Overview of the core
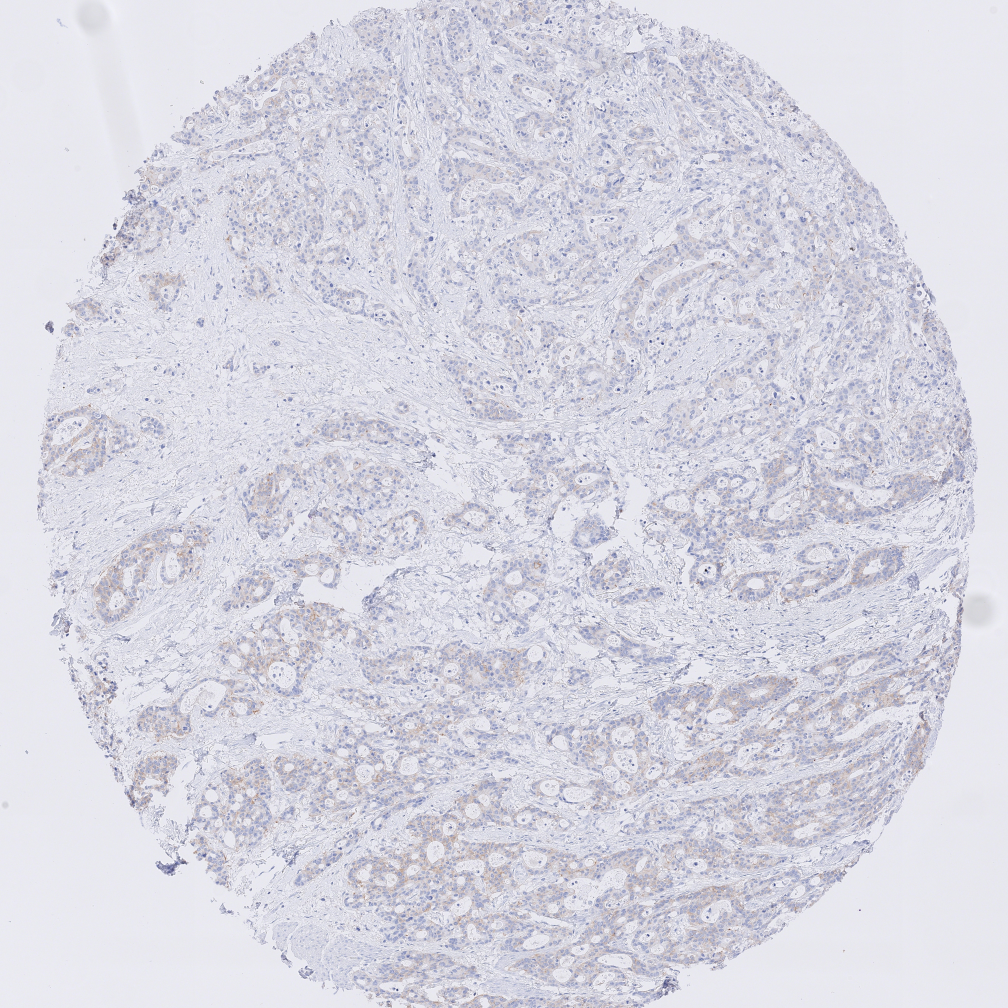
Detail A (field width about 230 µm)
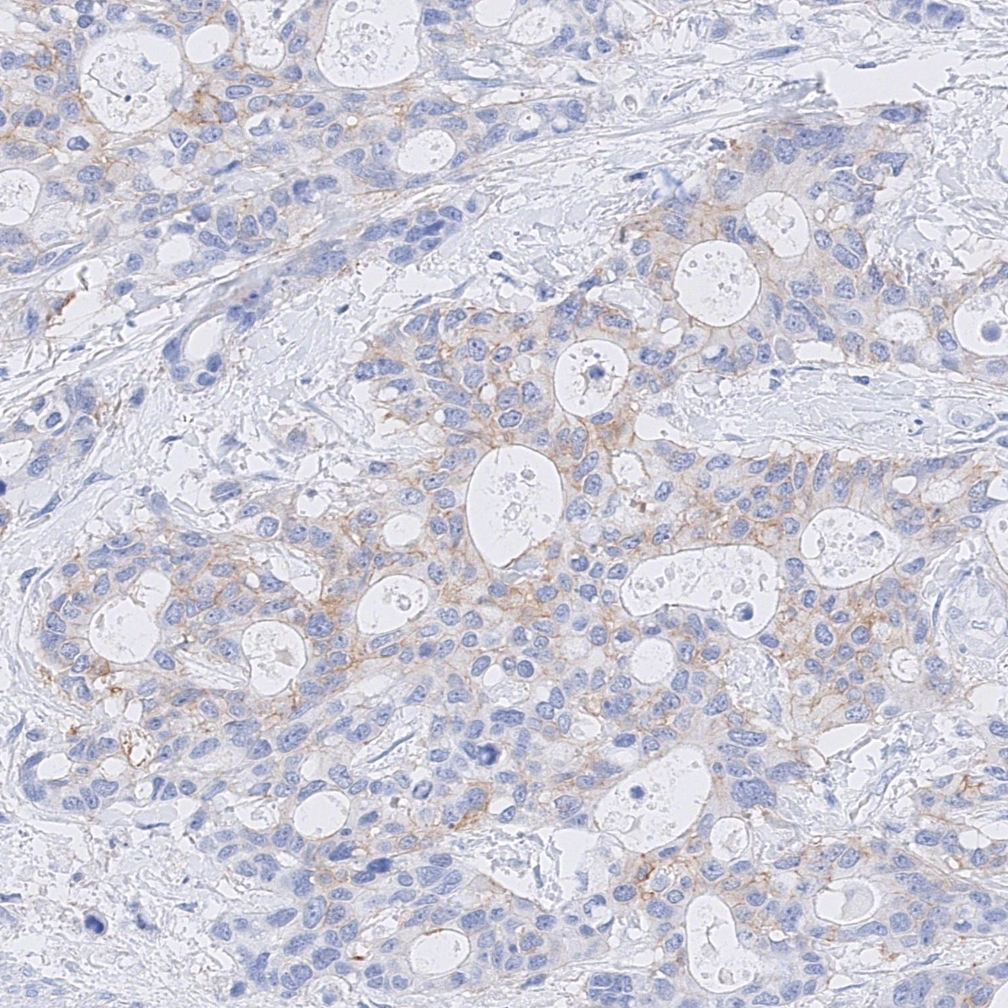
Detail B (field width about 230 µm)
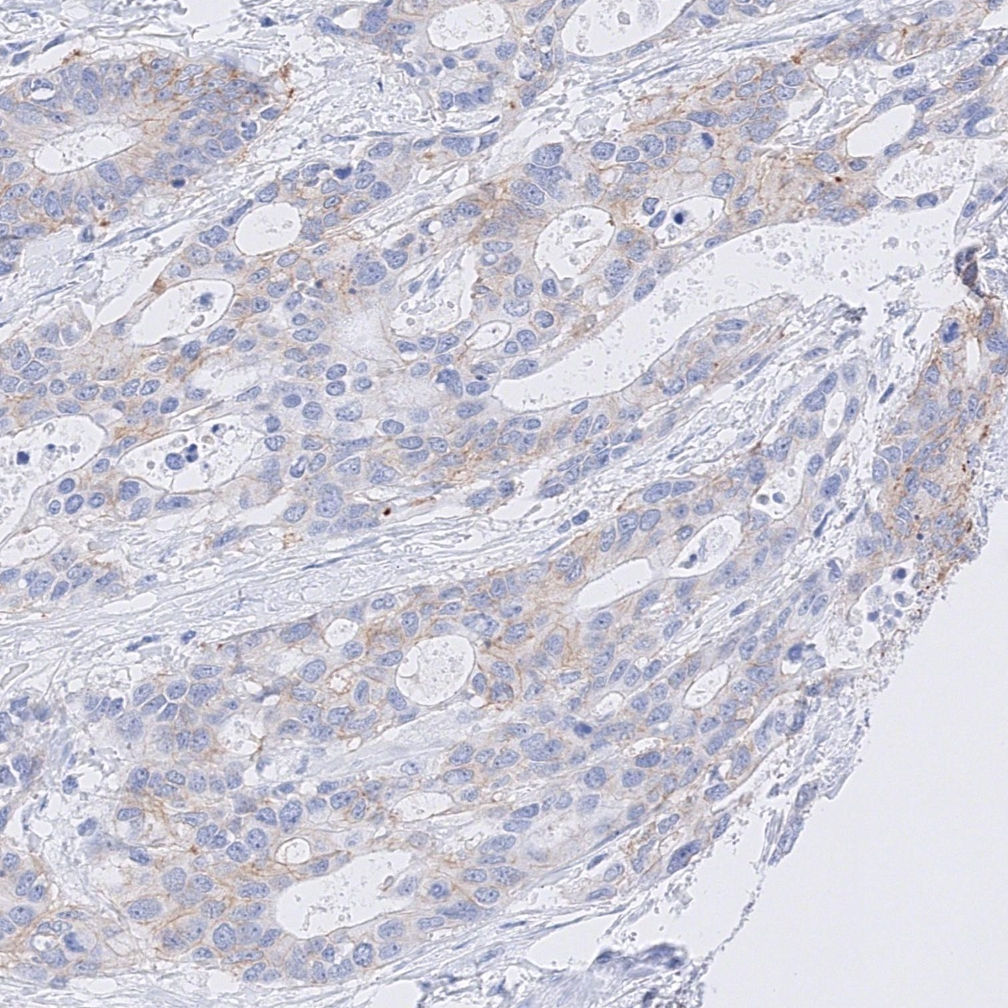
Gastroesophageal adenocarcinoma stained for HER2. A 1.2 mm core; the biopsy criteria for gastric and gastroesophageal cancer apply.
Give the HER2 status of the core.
HER2 status: negative.